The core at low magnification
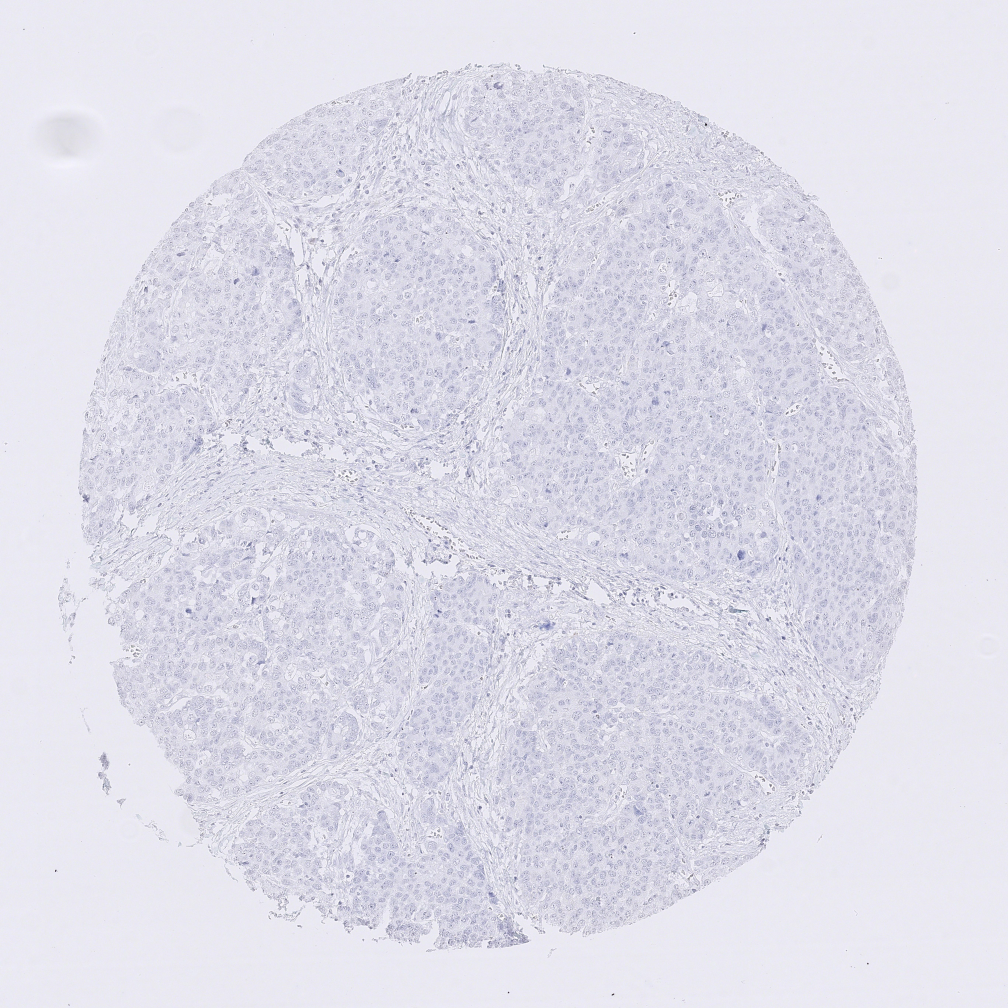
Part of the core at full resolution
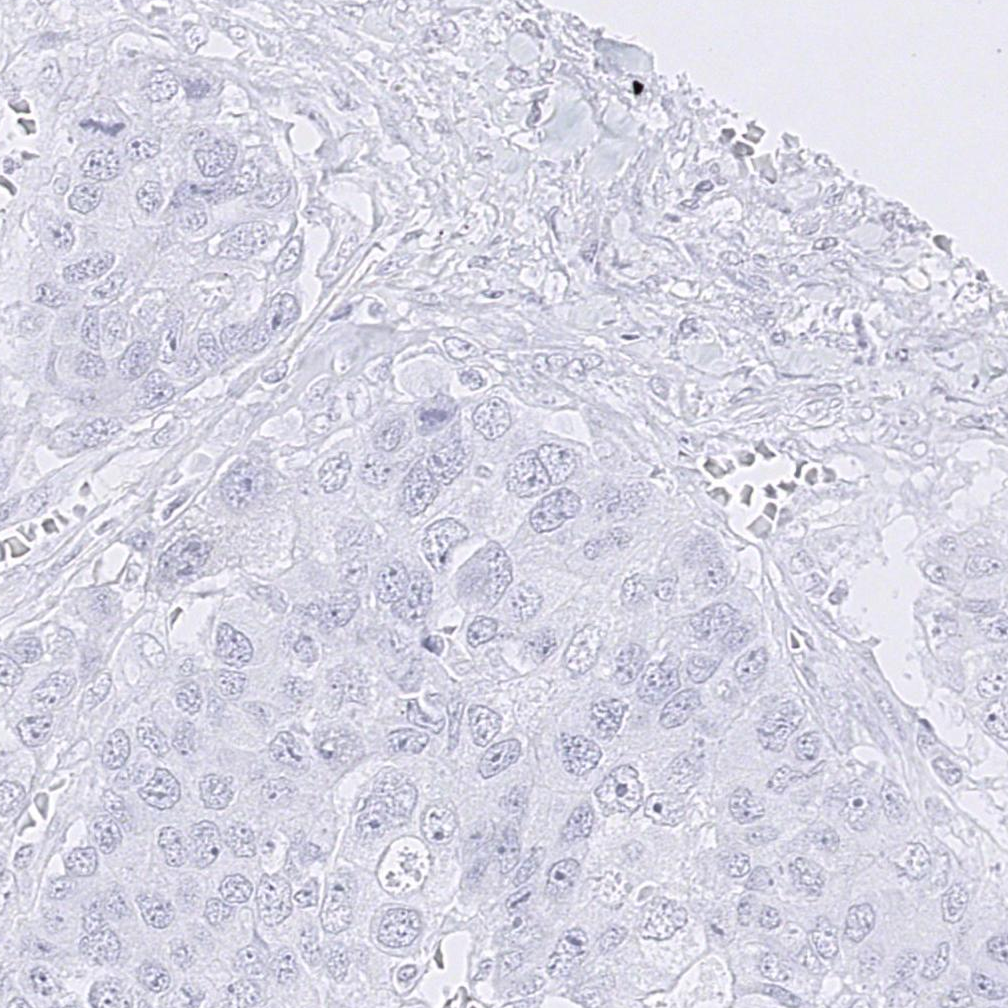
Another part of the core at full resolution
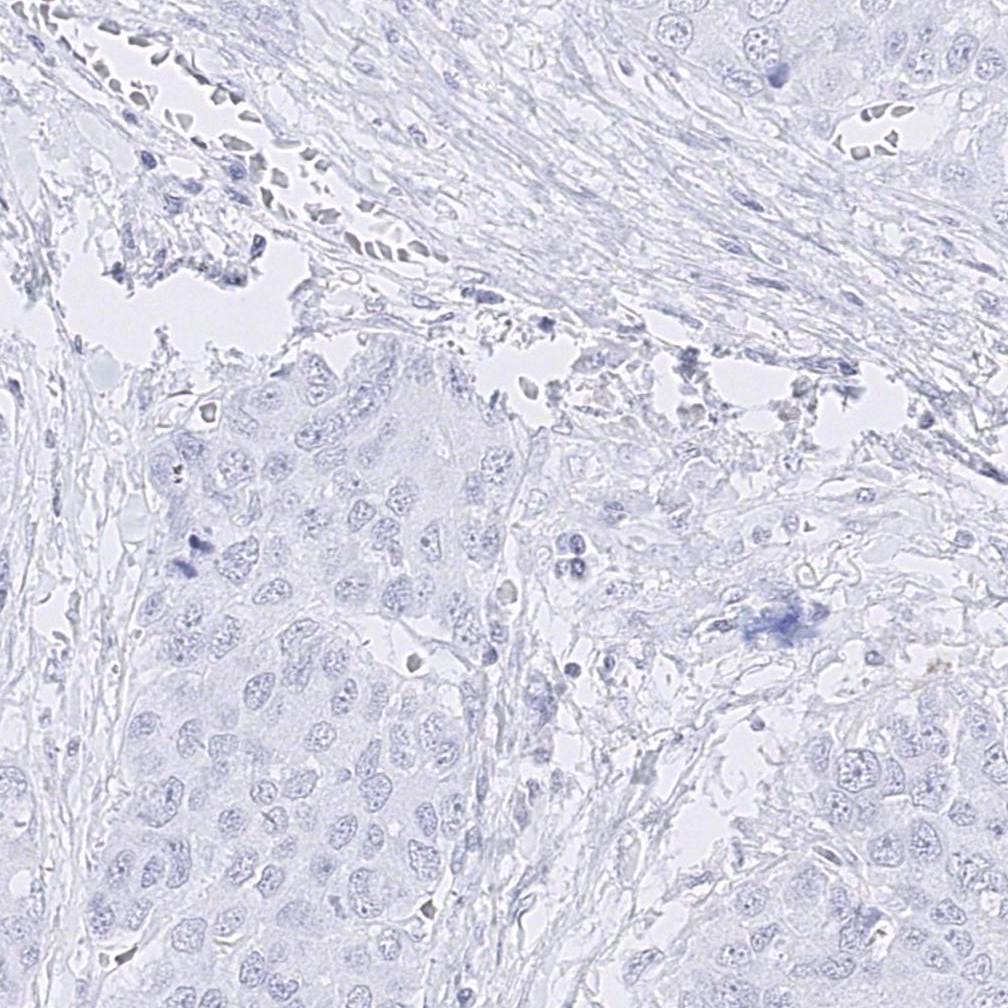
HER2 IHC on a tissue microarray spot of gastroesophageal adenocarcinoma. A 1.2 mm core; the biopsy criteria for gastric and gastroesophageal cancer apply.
IHC score: 0
Interpretation: negative